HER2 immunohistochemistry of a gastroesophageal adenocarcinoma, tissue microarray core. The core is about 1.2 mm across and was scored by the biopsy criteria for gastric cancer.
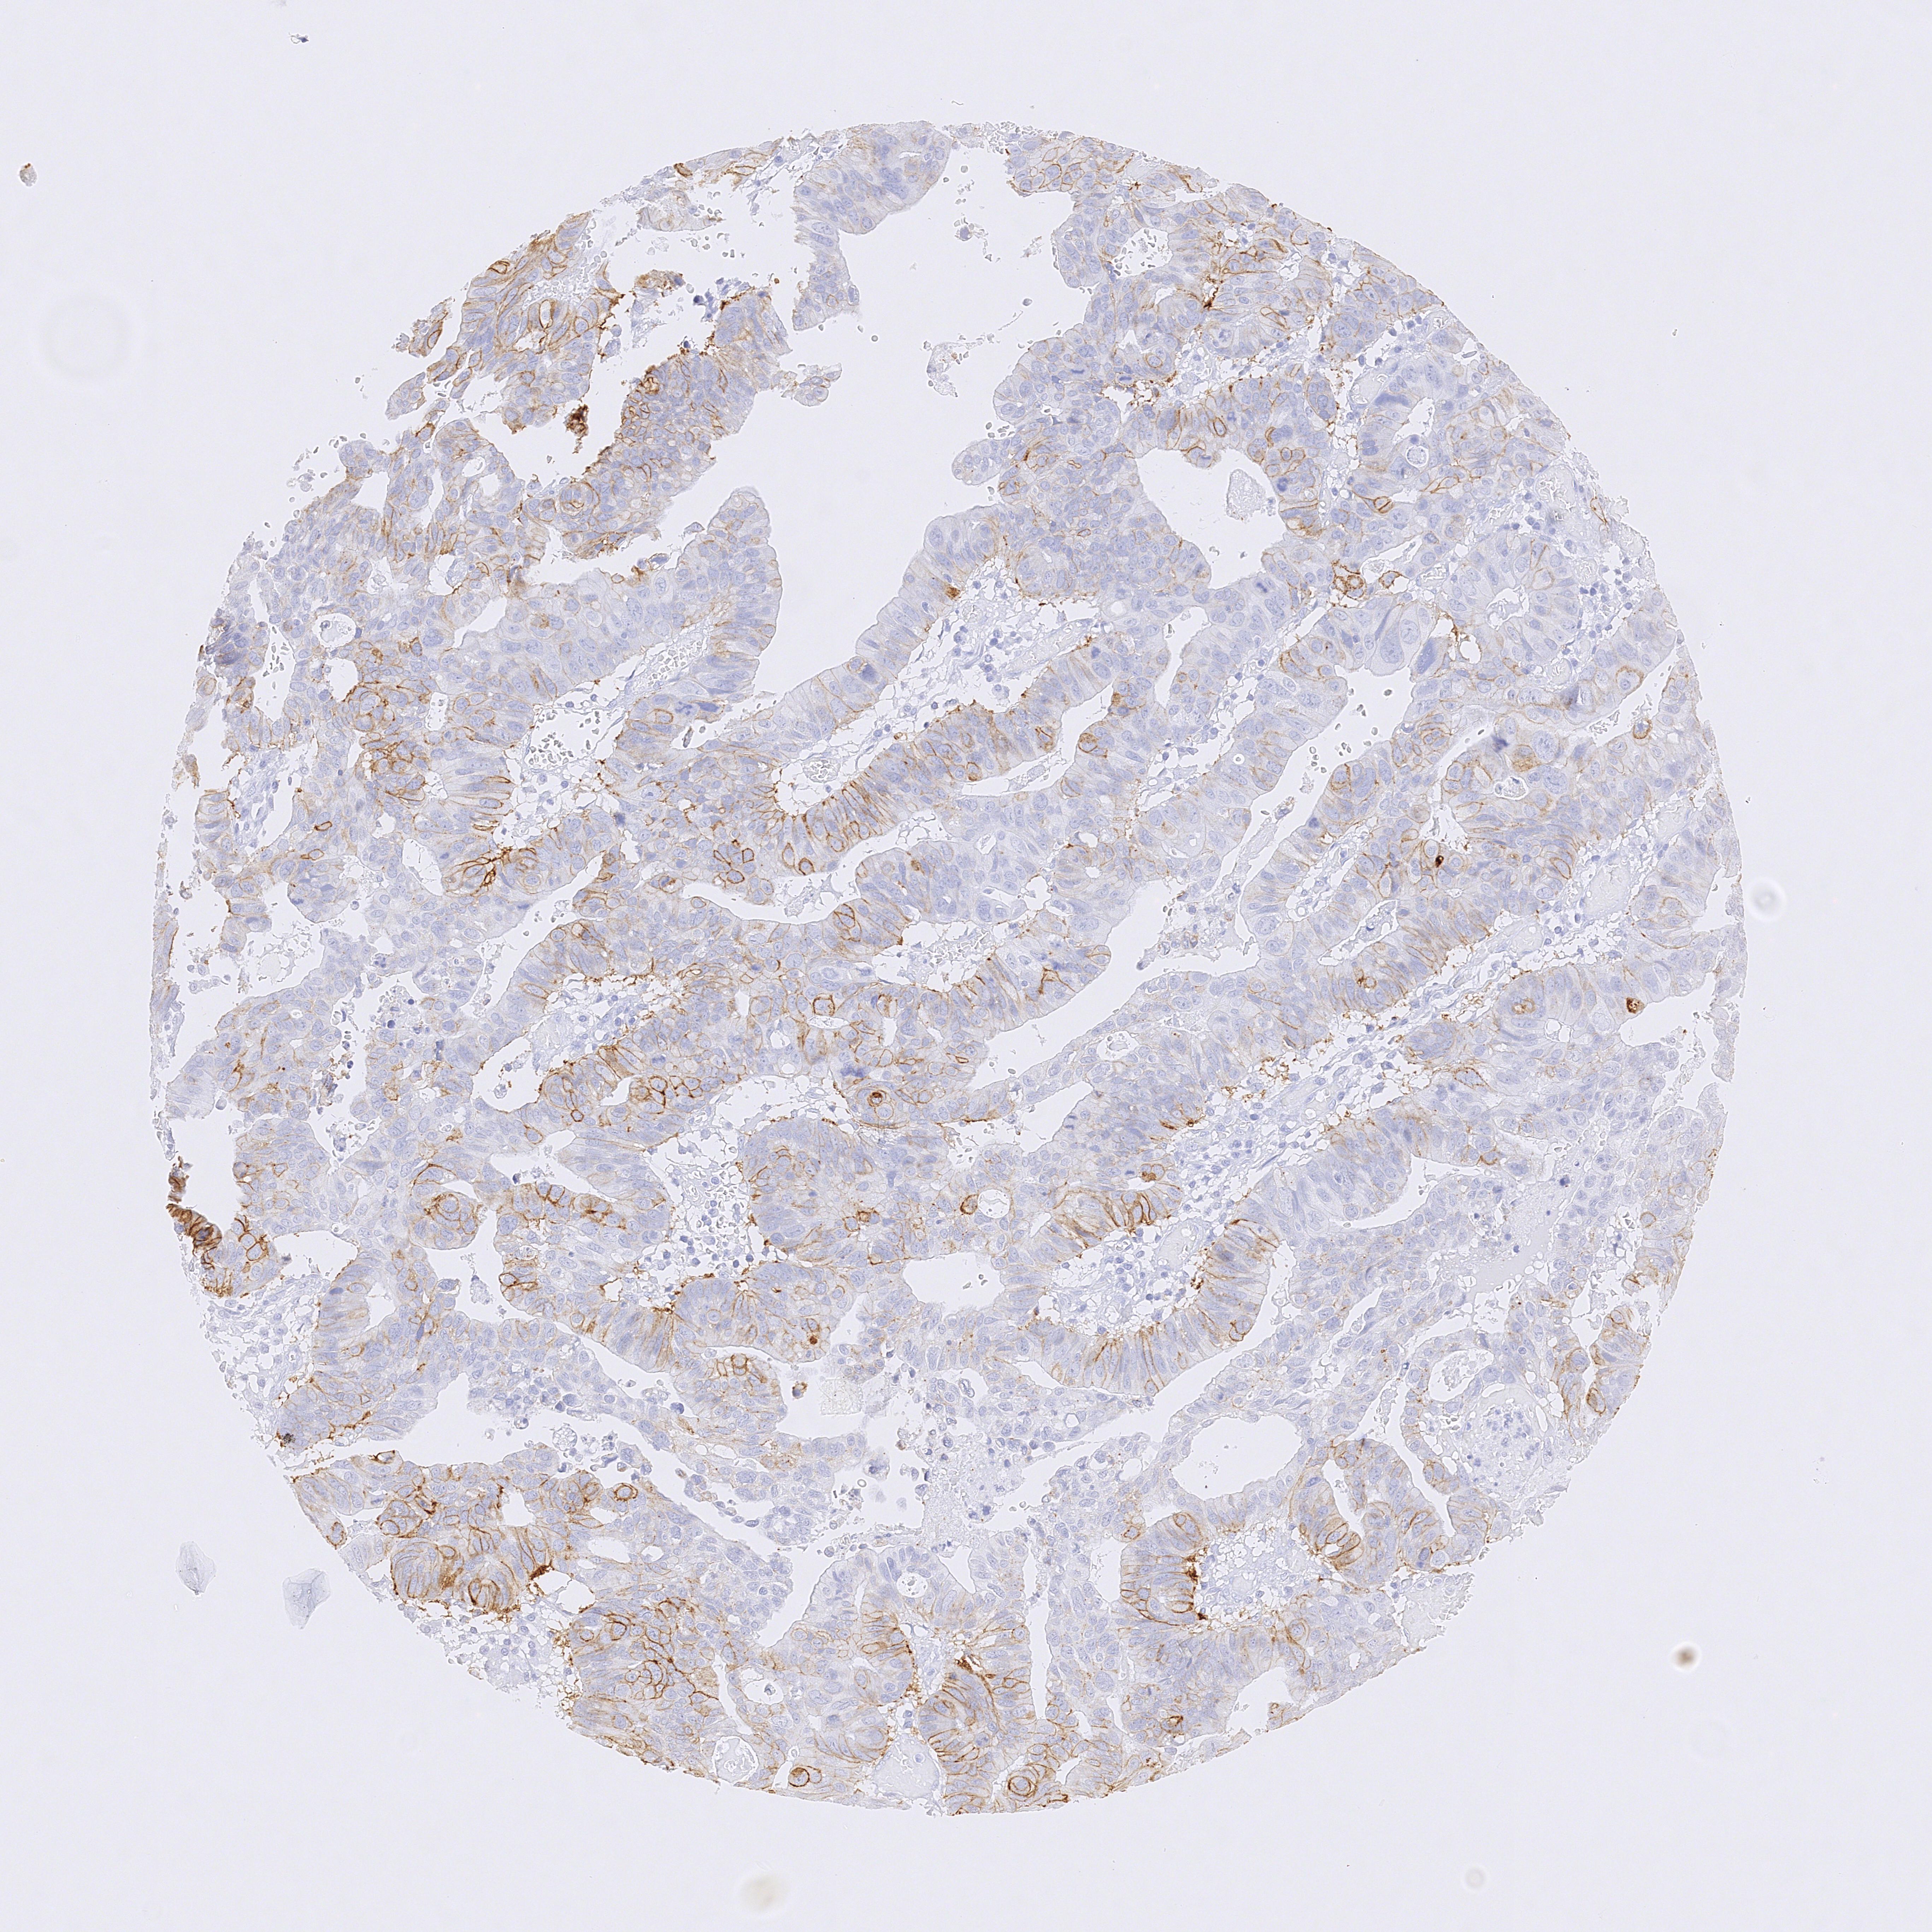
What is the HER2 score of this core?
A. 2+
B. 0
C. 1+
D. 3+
A. 2+
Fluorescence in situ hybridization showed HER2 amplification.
The final HER2 status is positive.